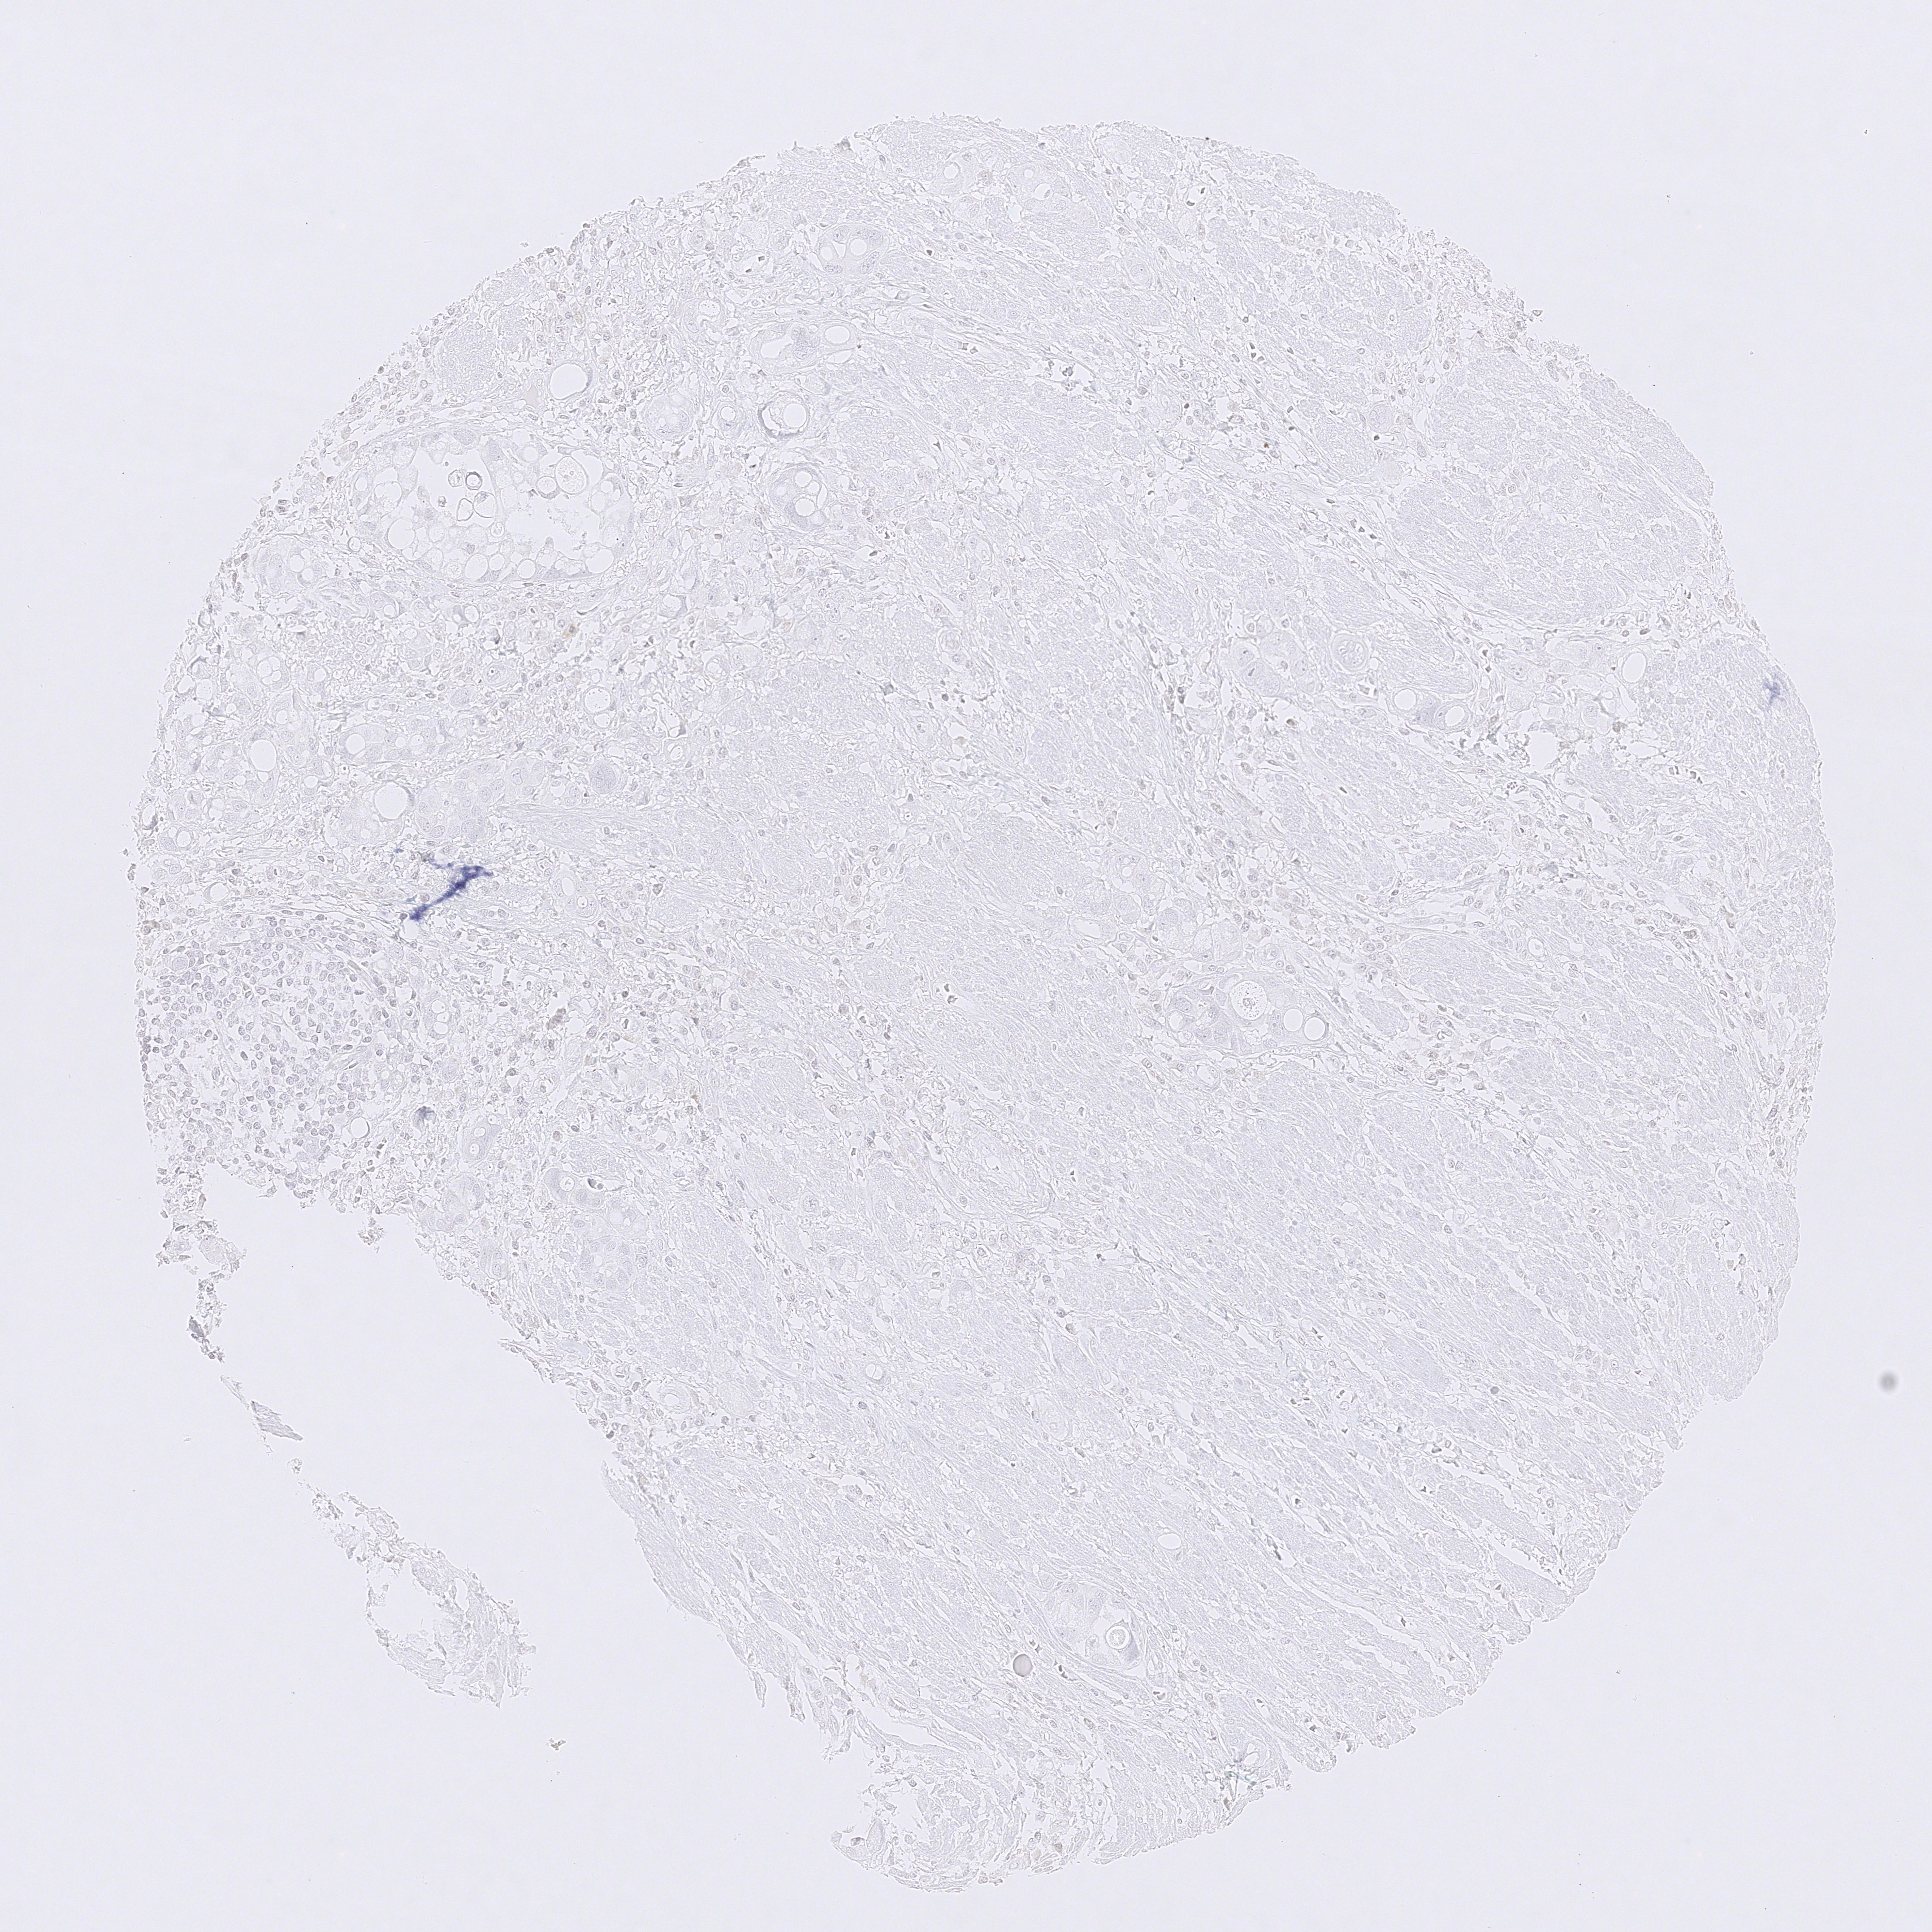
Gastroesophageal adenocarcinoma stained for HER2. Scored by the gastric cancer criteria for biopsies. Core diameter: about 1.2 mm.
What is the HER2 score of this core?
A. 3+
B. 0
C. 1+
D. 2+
B. 0